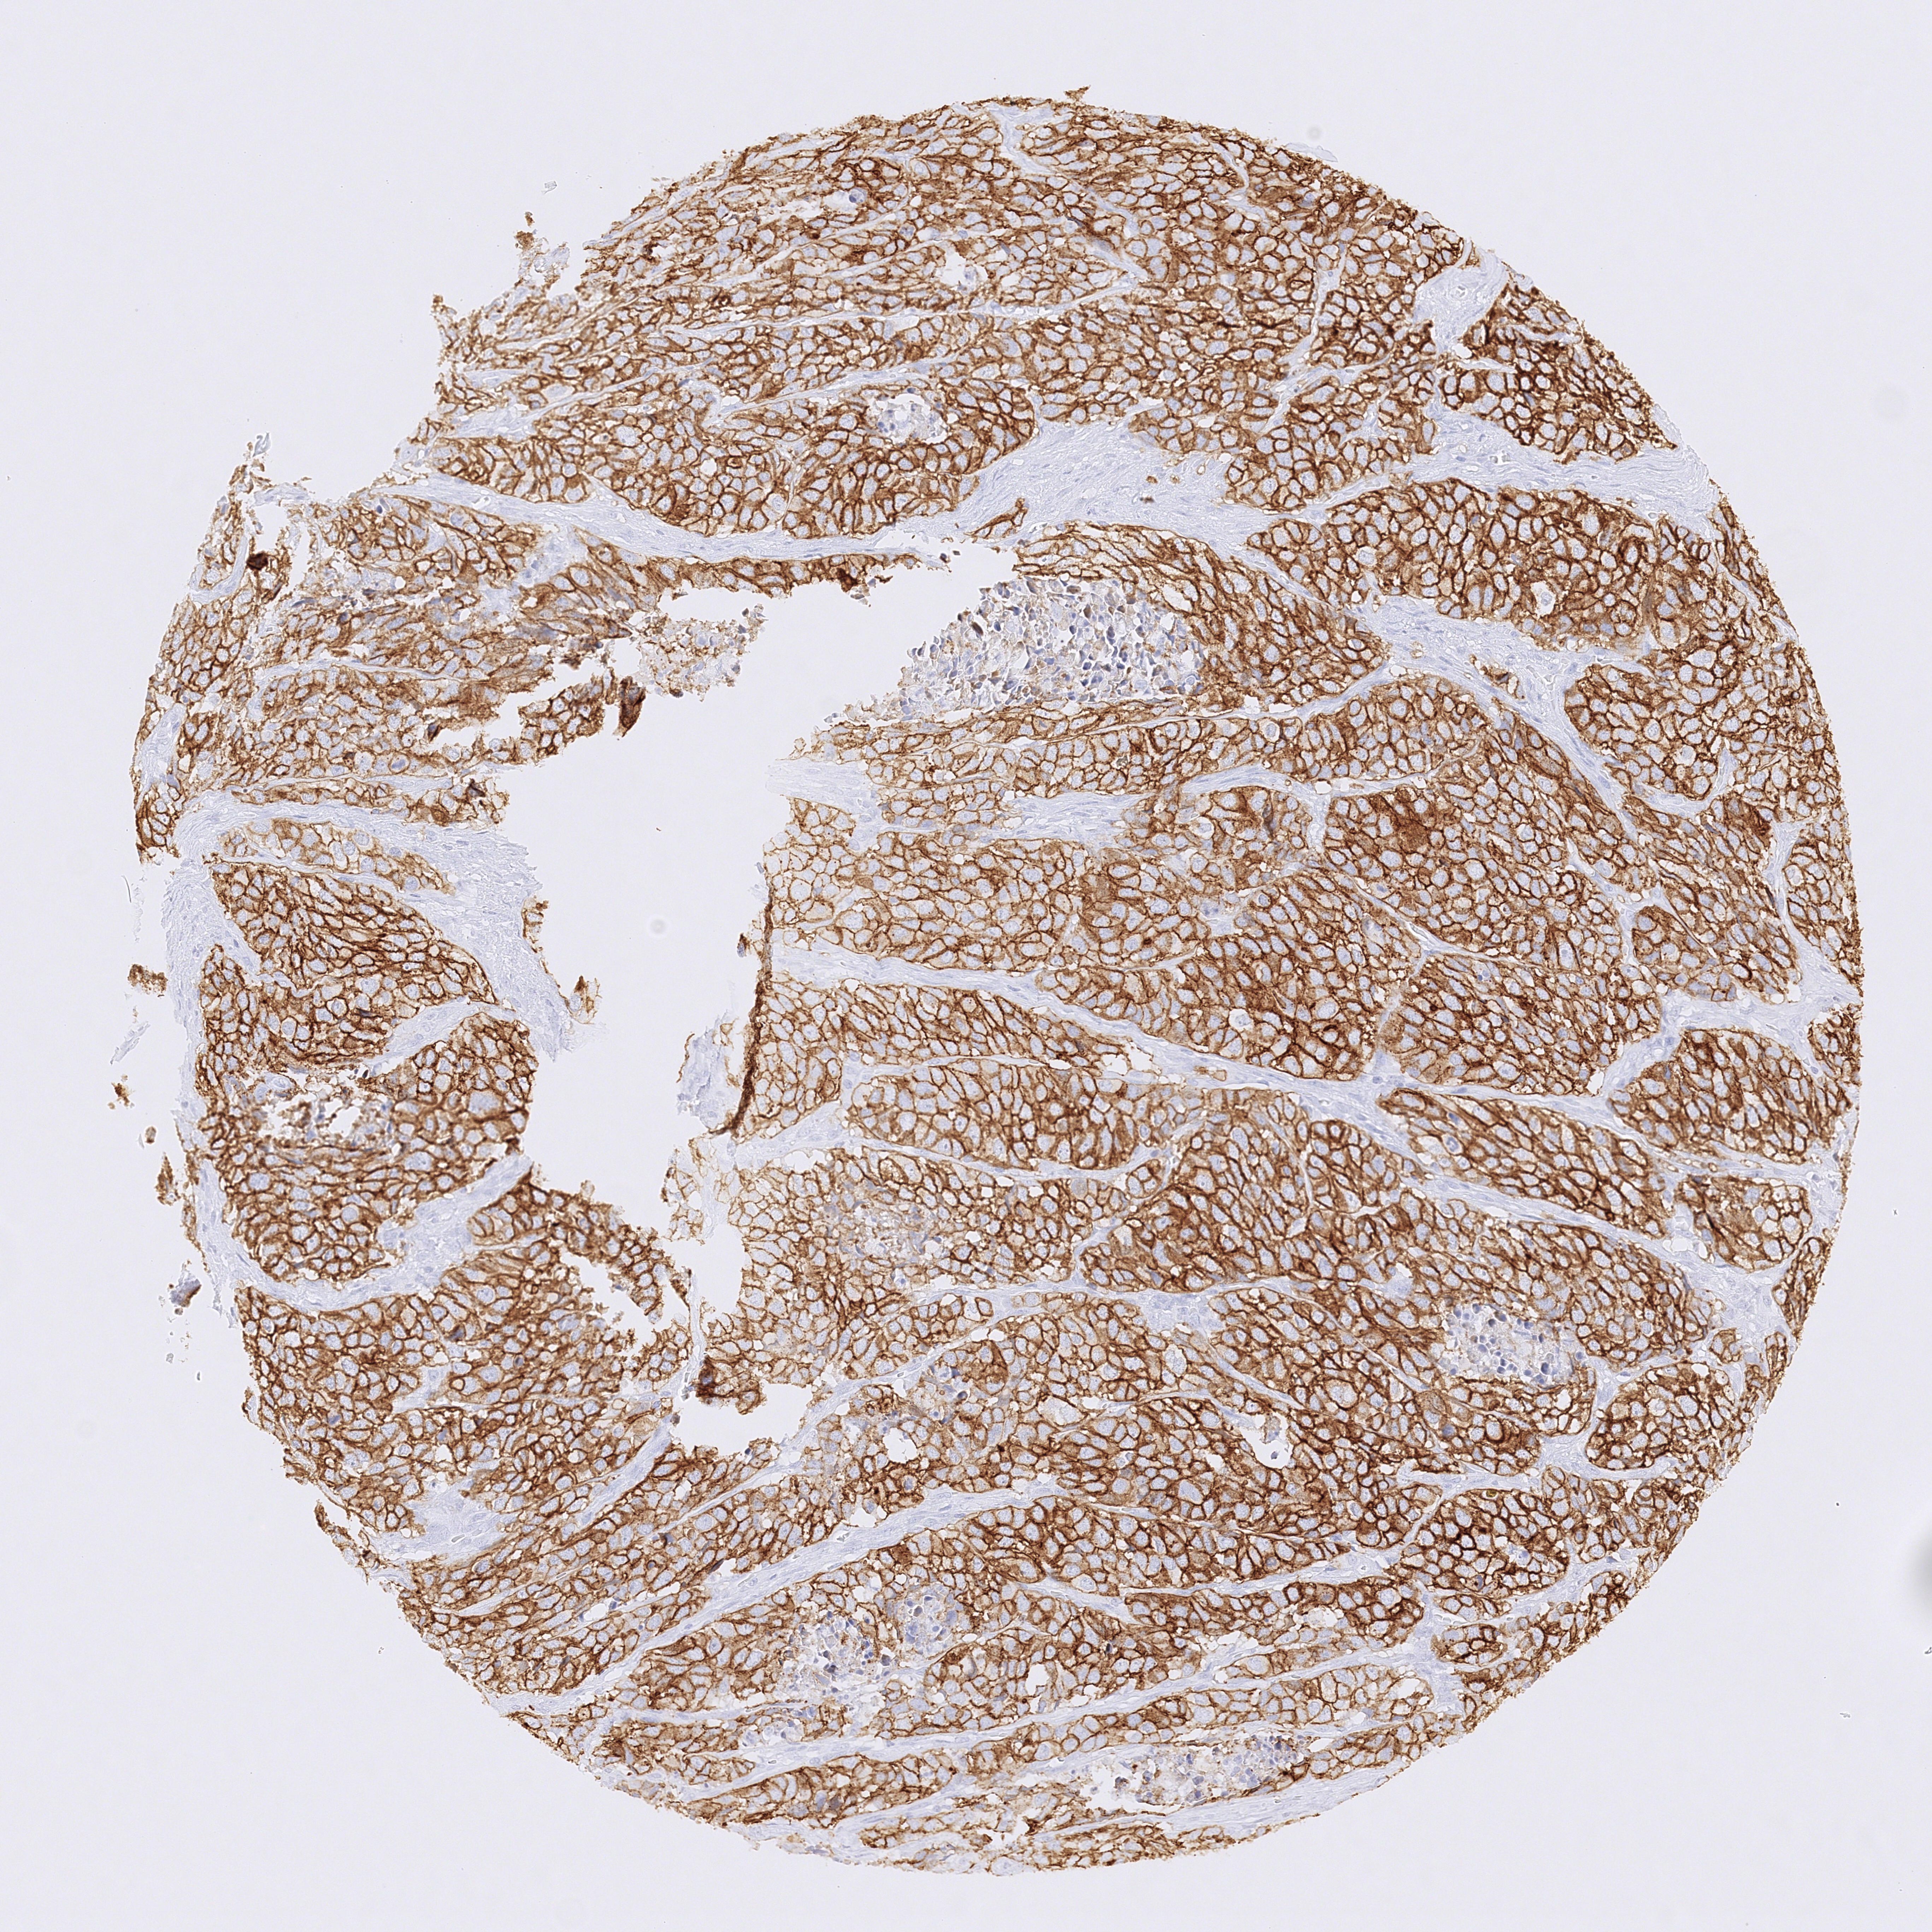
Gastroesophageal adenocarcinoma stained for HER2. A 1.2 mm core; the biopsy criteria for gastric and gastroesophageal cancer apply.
HER2 score: 3+ (positive).